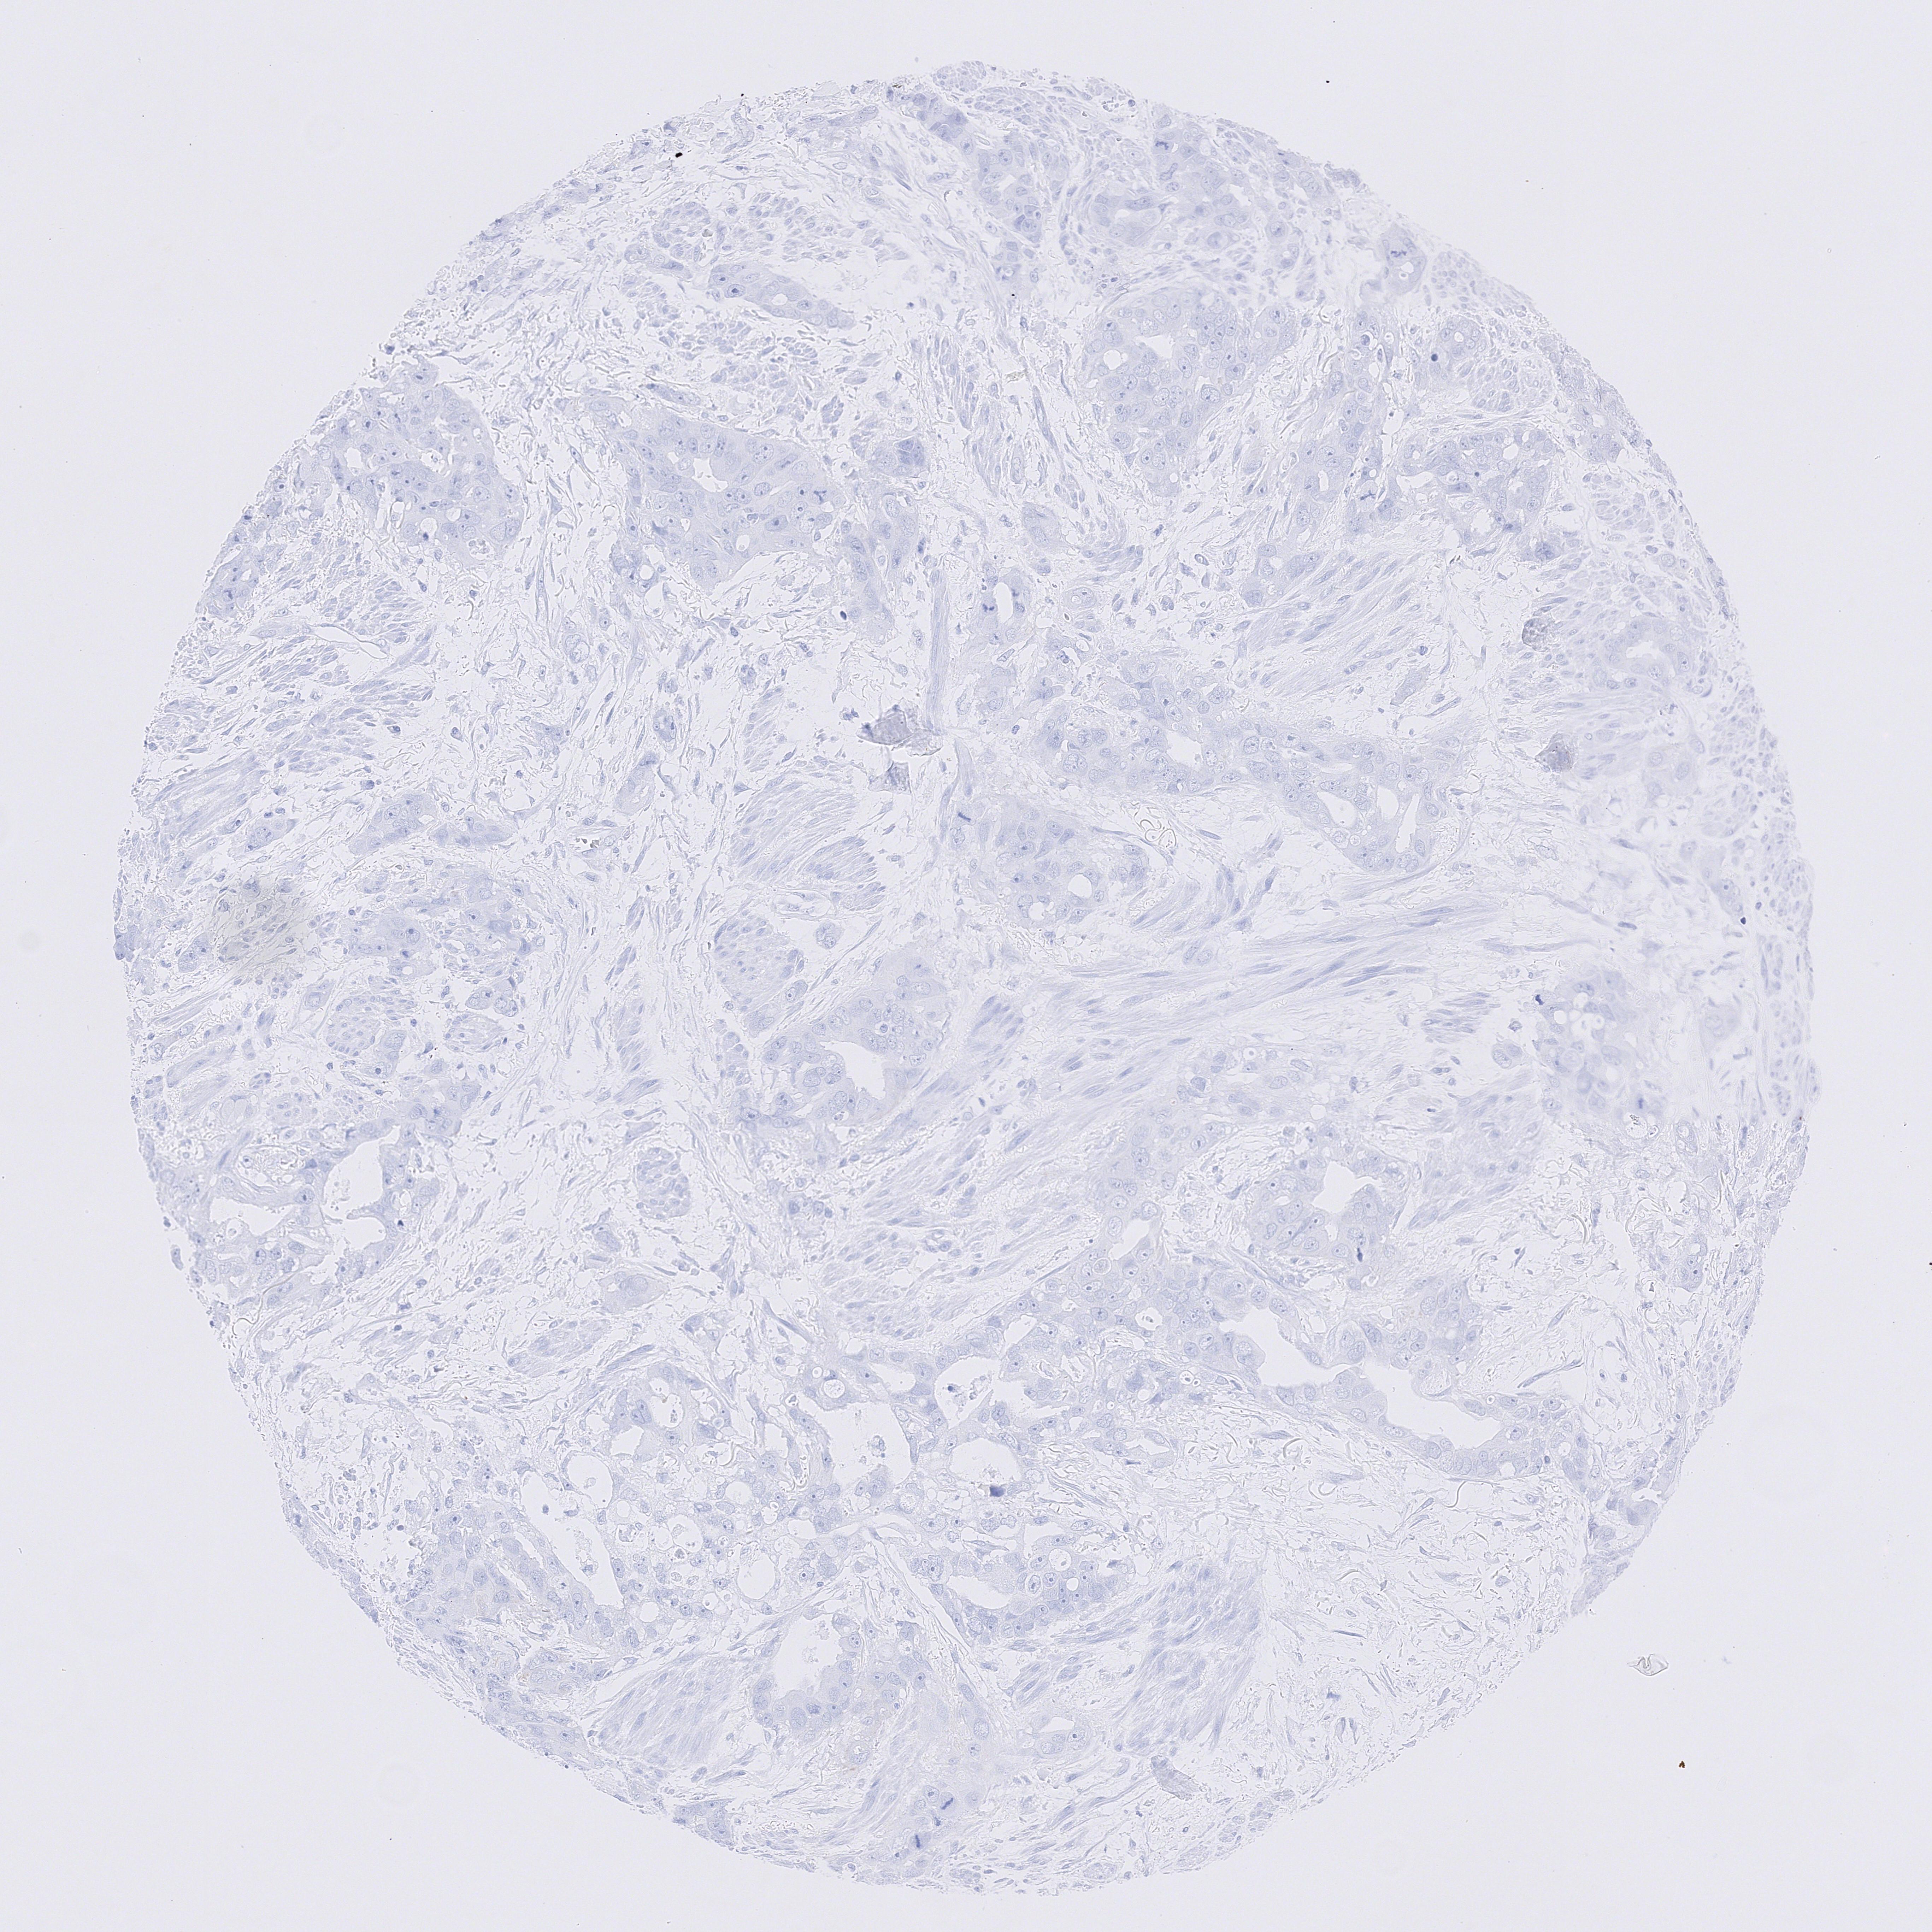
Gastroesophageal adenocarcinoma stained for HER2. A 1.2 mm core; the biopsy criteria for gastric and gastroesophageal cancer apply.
HER2 IHC score 0, negative.